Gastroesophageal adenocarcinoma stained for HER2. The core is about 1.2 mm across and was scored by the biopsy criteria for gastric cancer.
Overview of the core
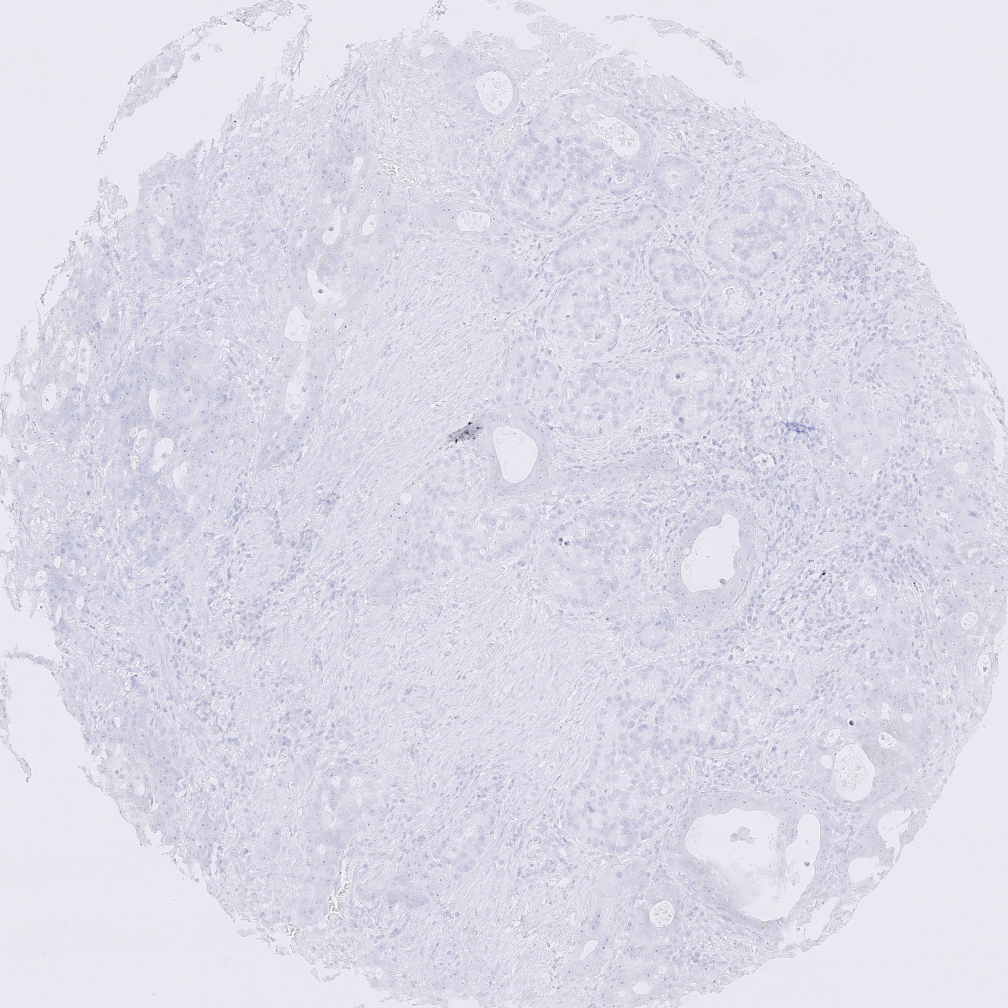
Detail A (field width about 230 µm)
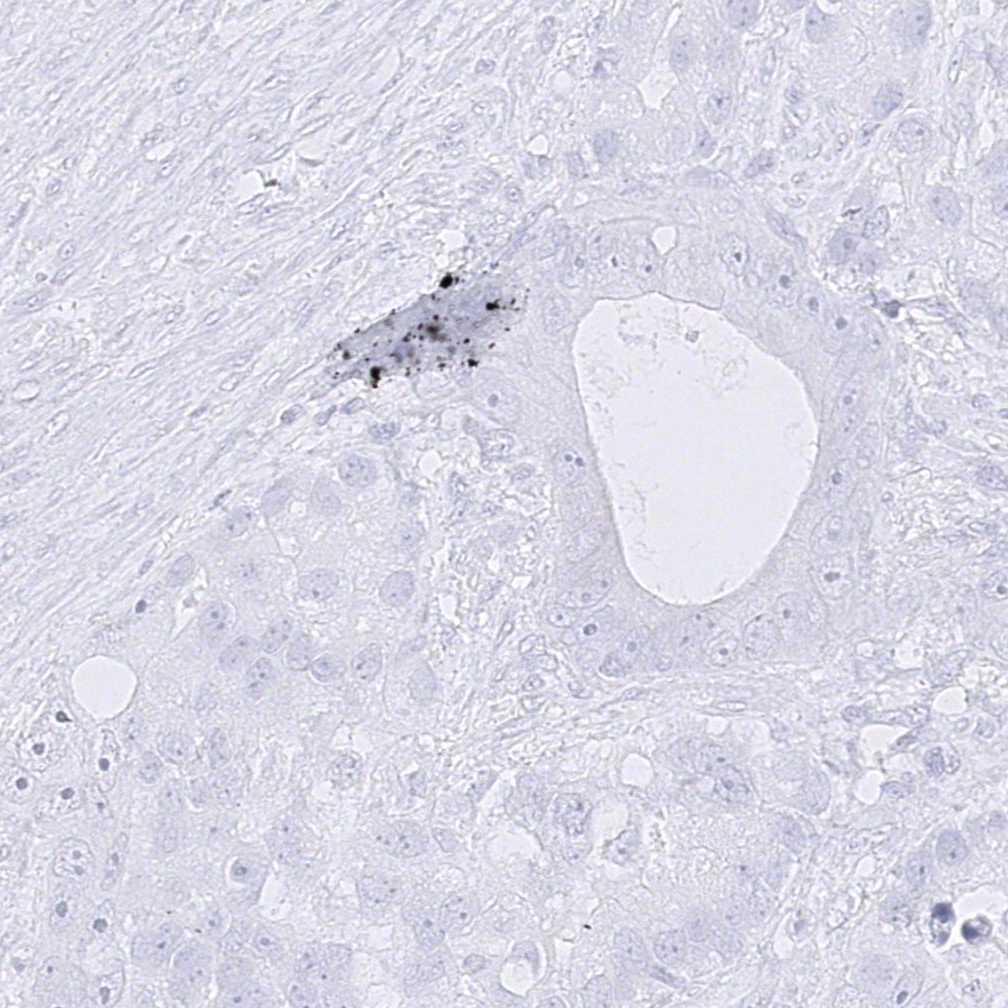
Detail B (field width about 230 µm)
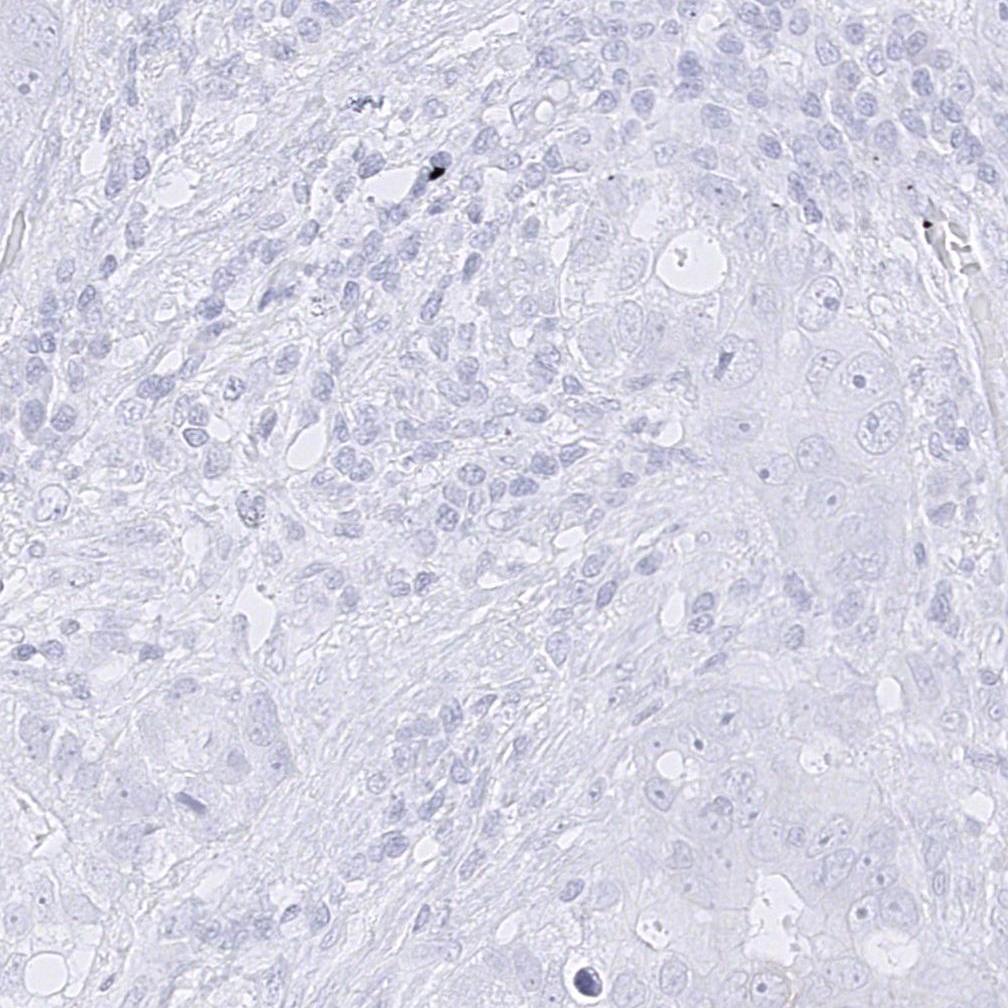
{"her2_ihc_score": "0", "interpretation": "negative"}